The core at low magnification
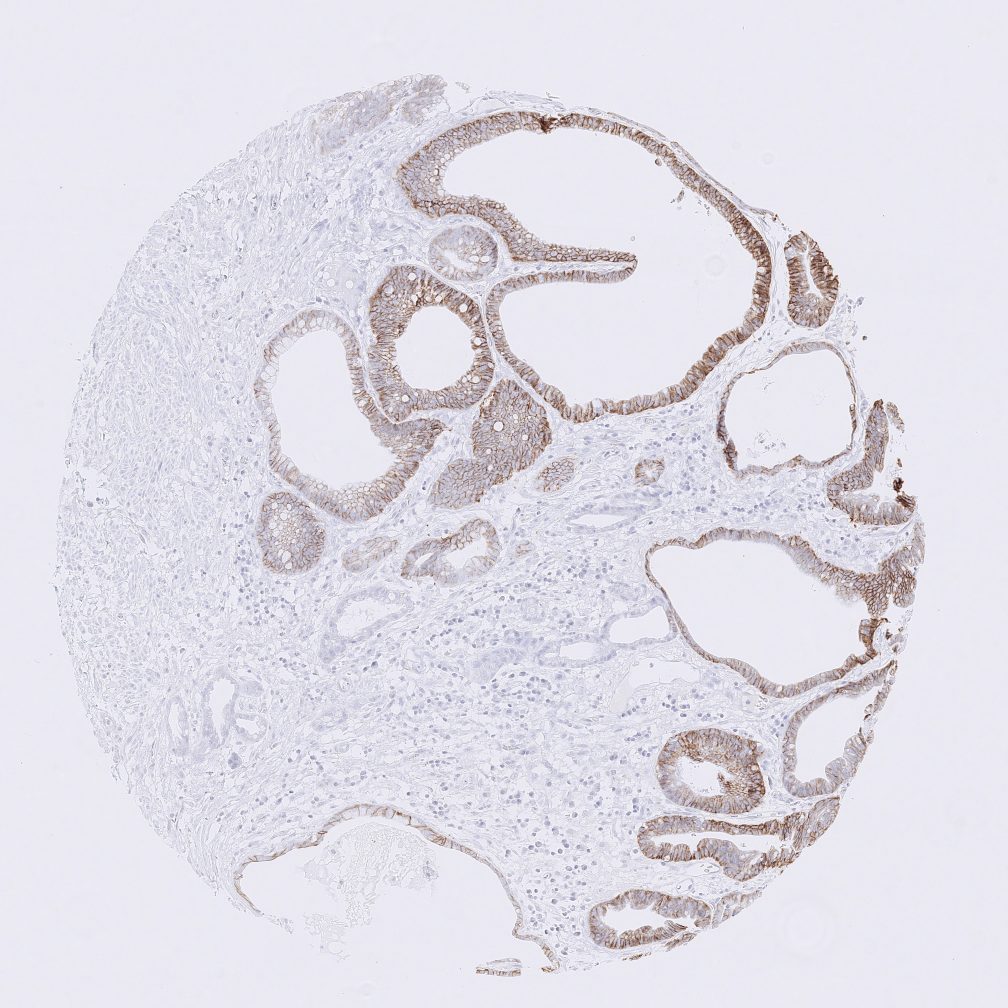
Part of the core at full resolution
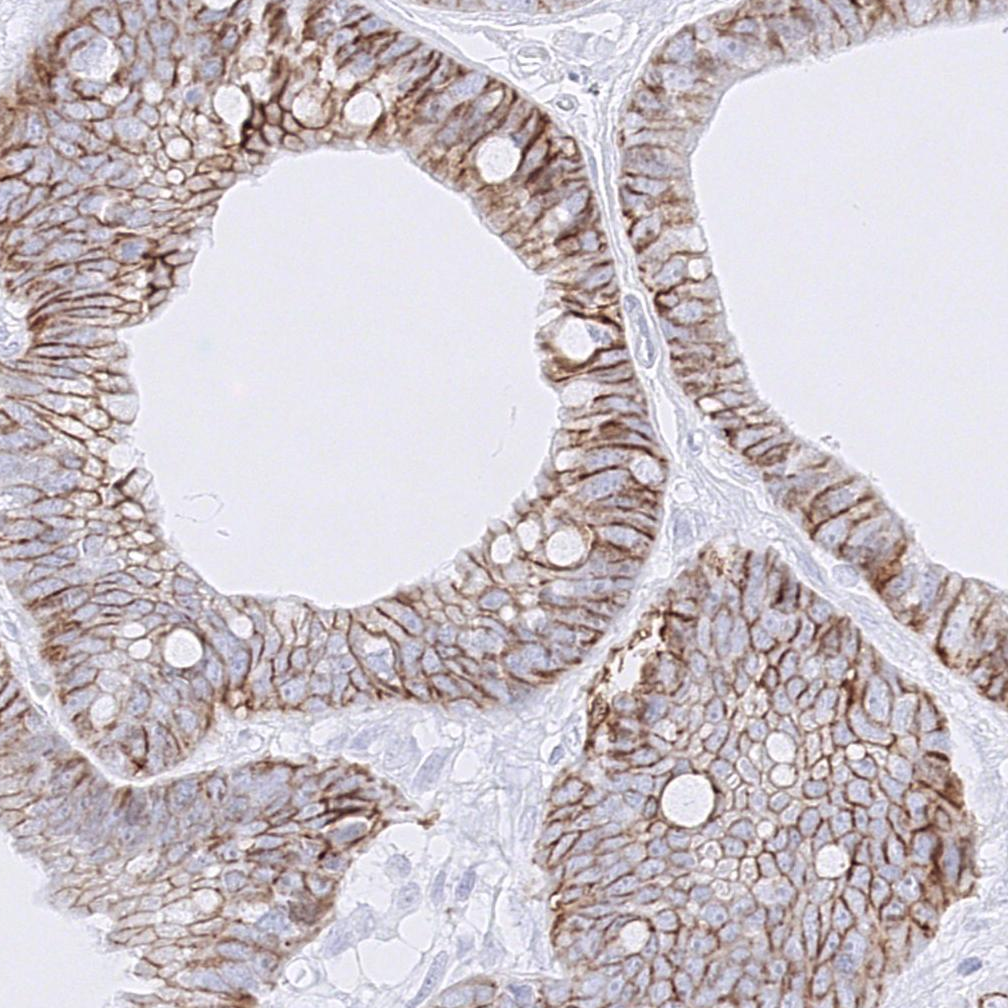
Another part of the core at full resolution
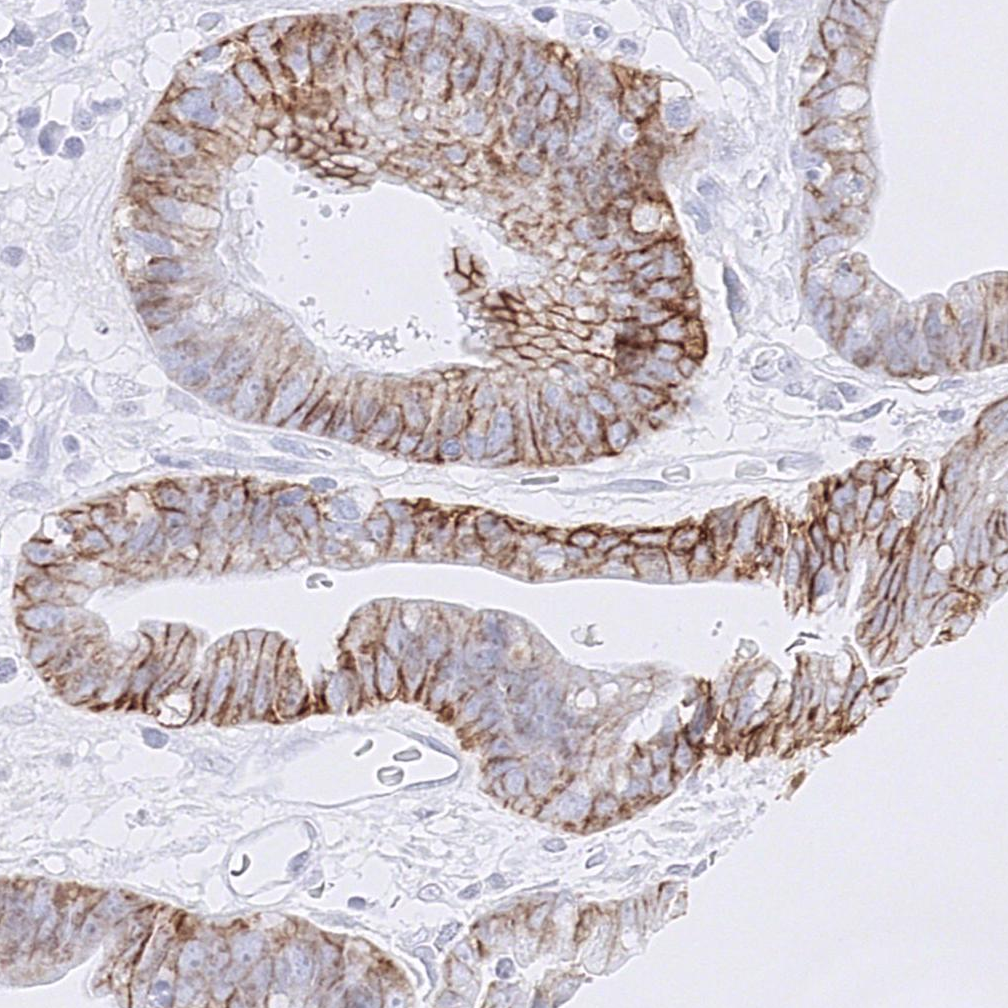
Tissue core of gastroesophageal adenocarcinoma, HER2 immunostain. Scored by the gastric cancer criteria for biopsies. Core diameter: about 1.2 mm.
IHC score: 3+
Interpretation: positive